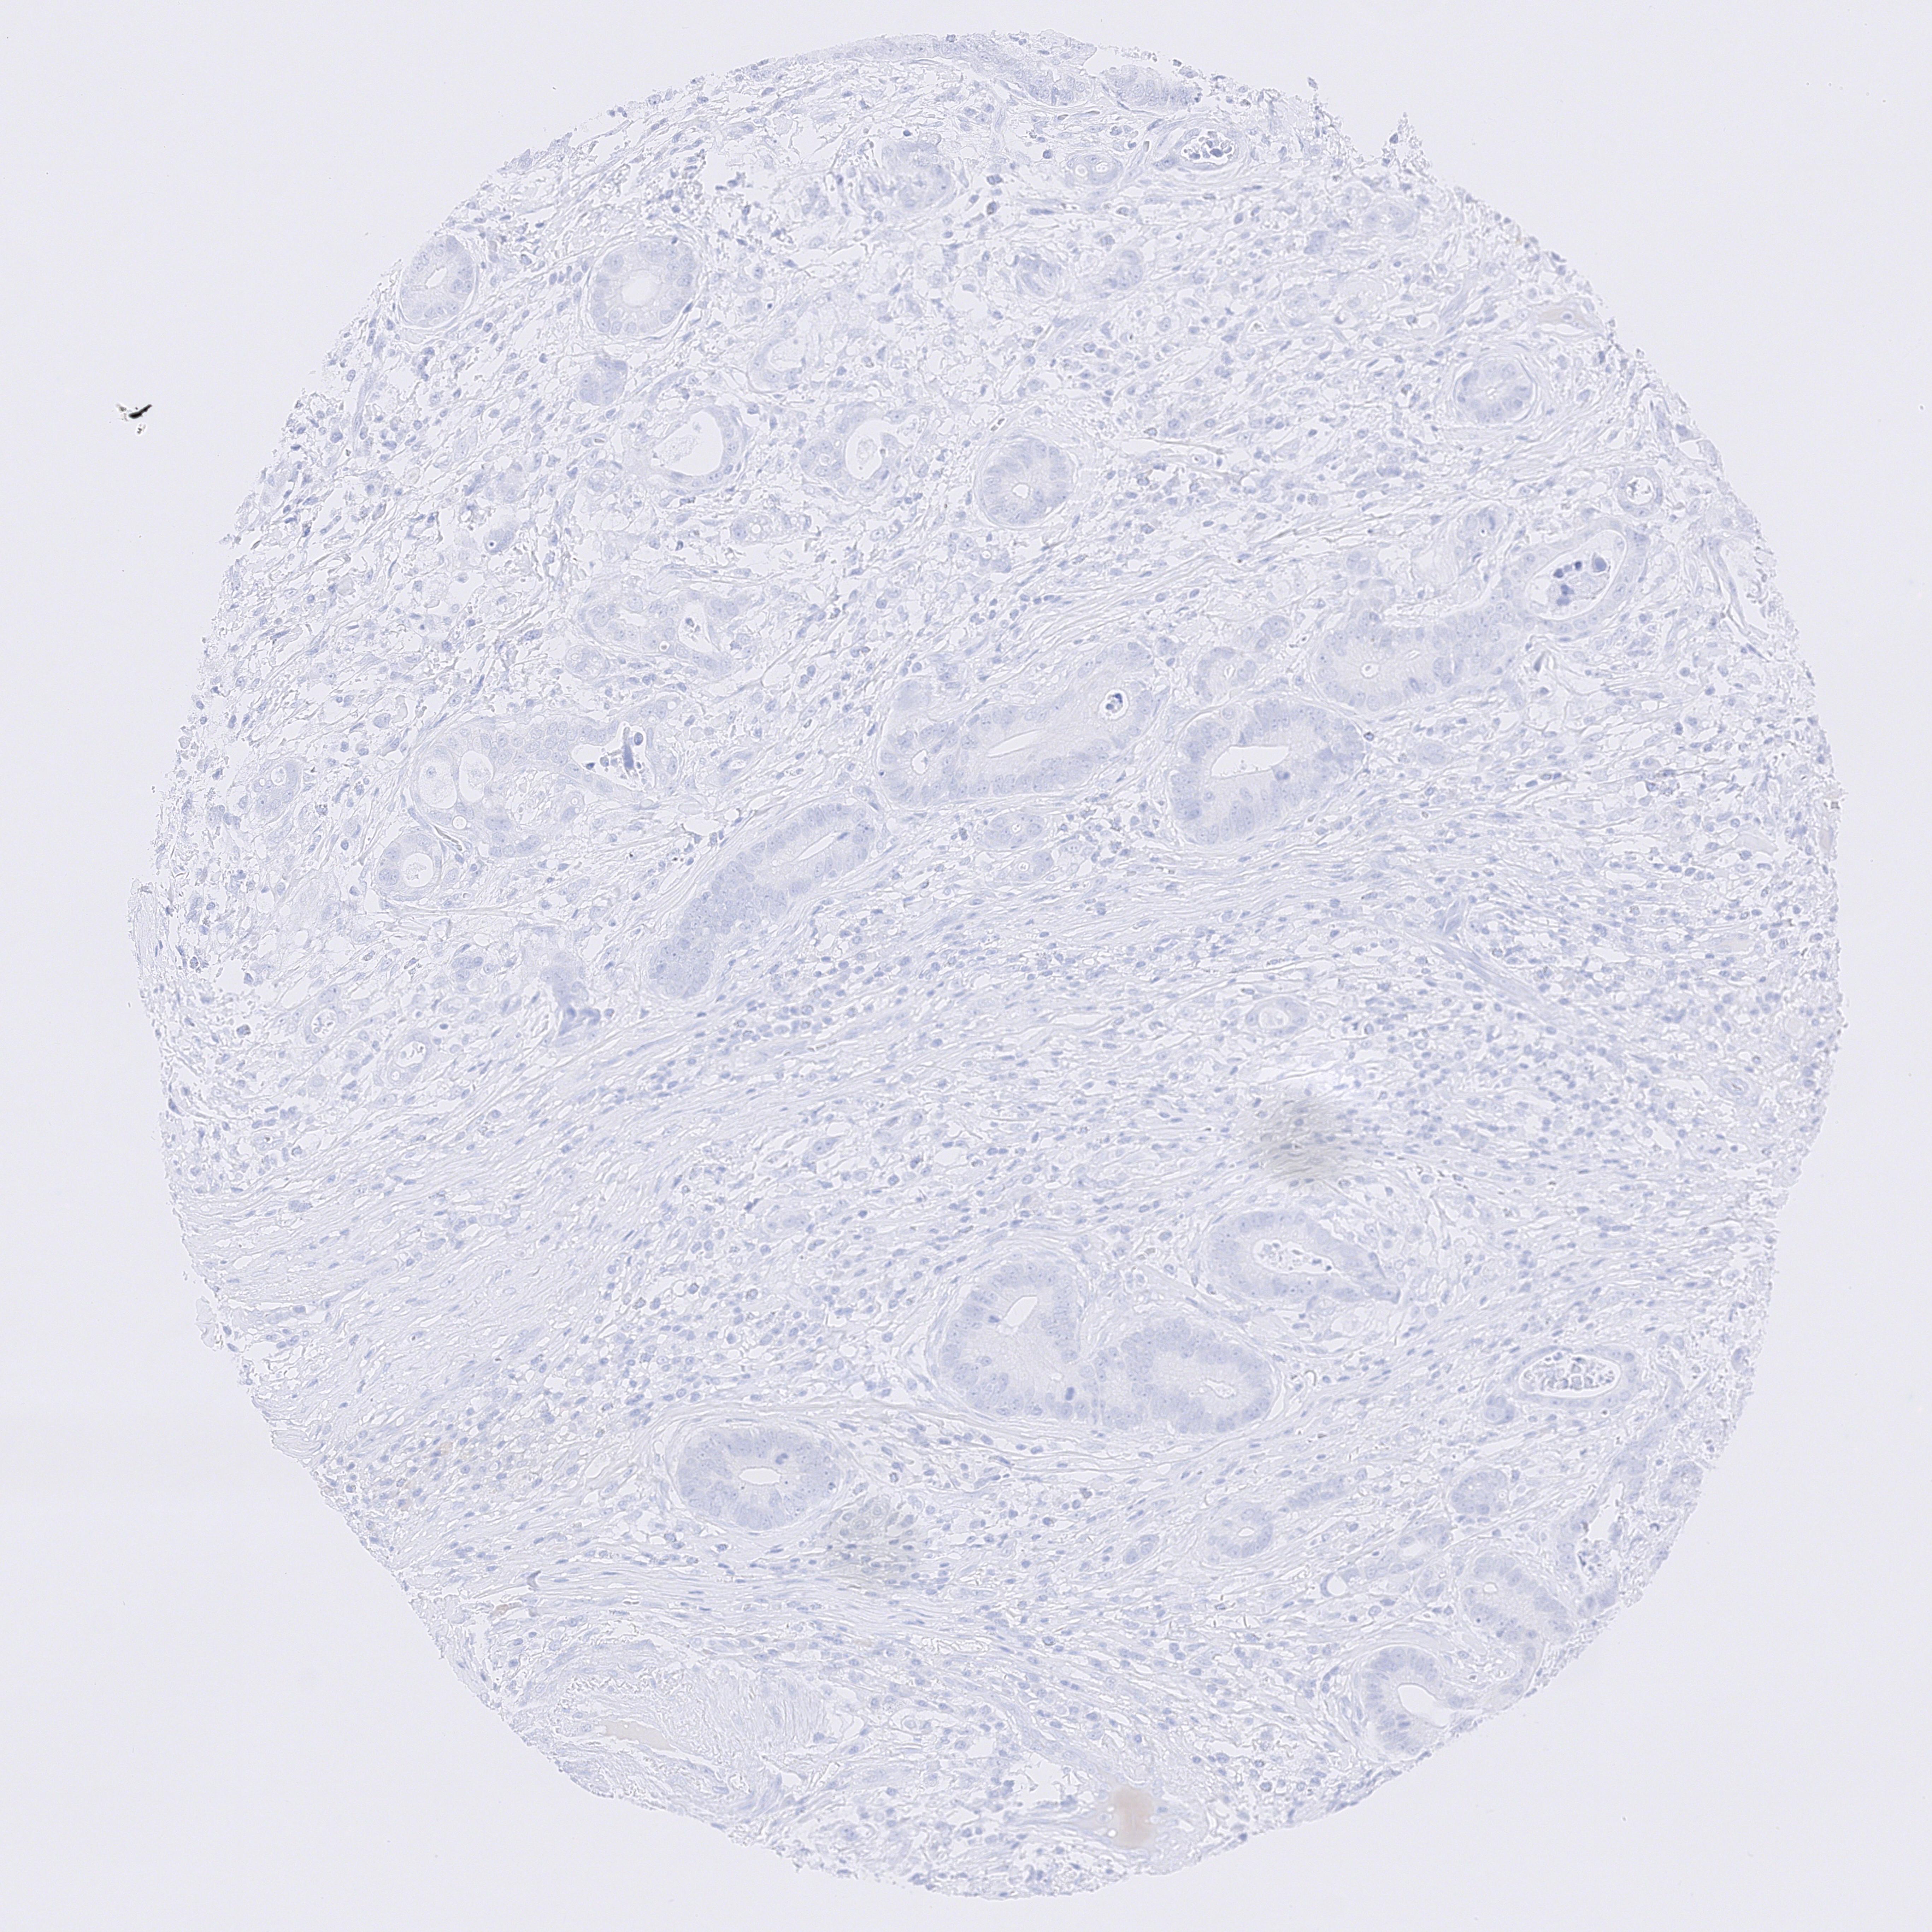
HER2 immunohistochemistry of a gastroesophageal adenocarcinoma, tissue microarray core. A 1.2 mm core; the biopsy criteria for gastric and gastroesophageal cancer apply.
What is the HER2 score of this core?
HER2 score: 0, negative. This score means no membrane staining, or staining in fewer than 5 tumor cells.